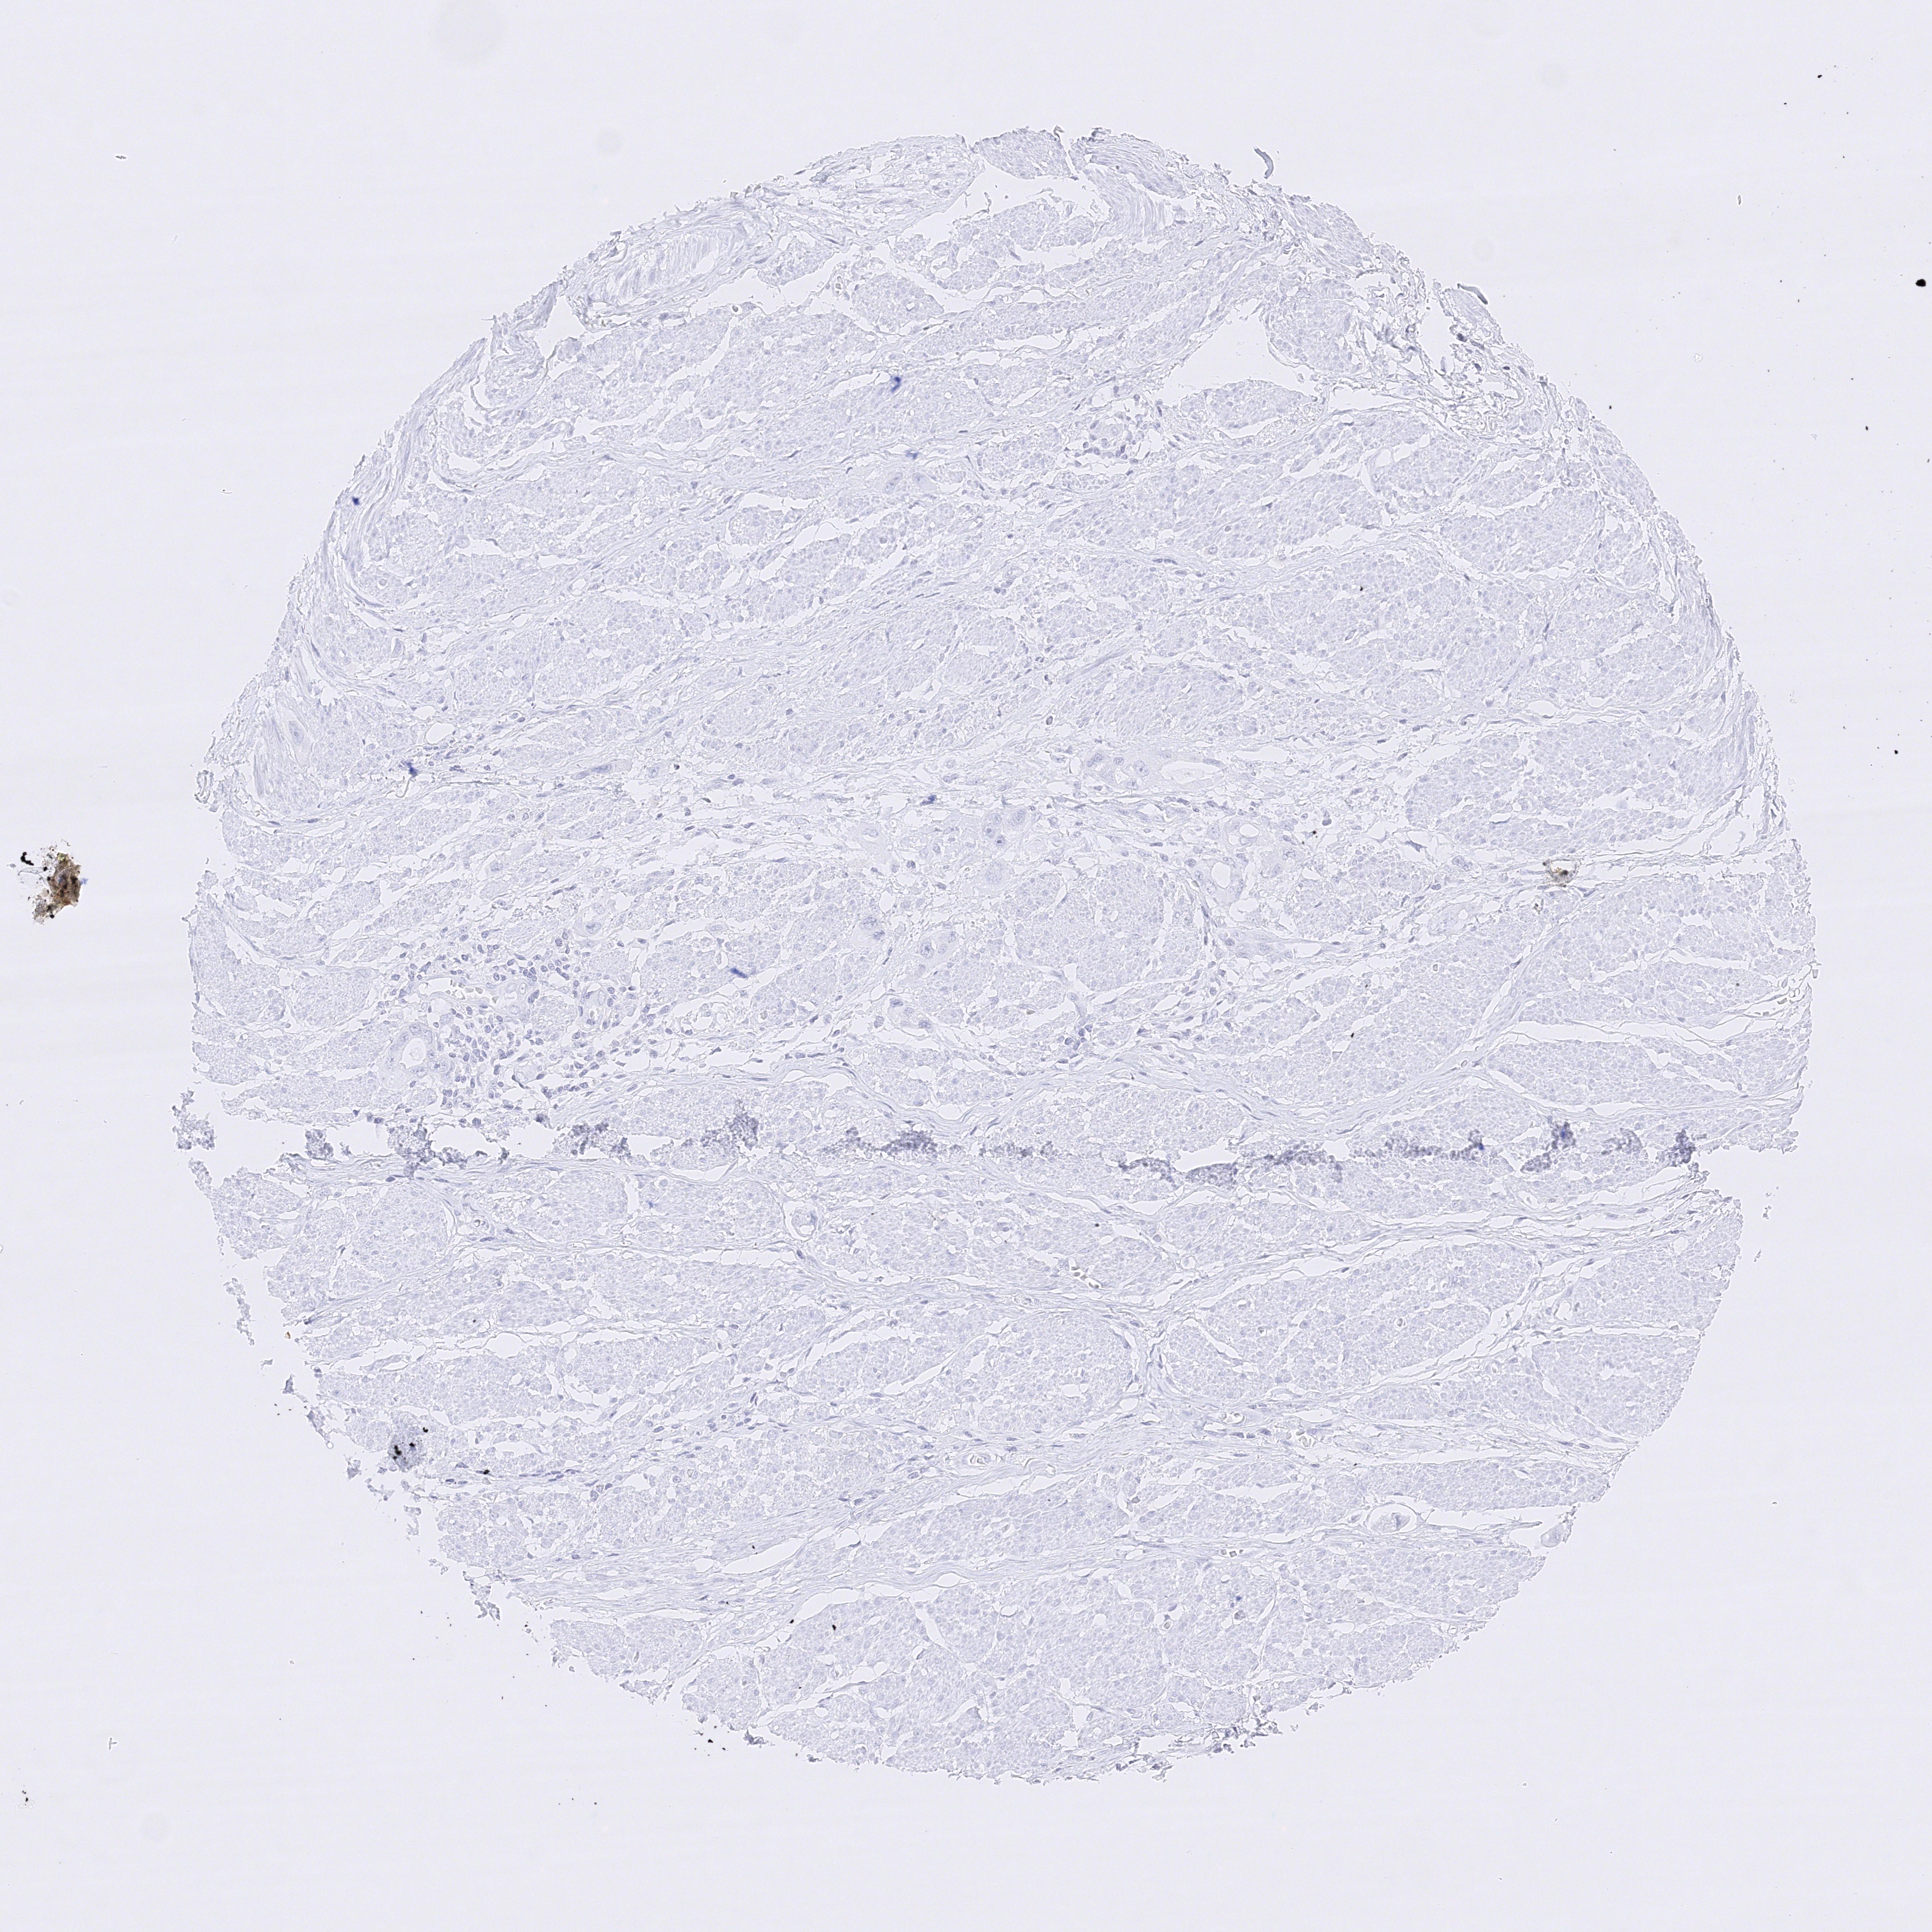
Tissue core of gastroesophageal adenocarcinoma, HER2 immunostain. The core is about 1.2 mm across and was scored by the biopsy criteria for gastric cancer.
HER2 IHC score 0, negative.